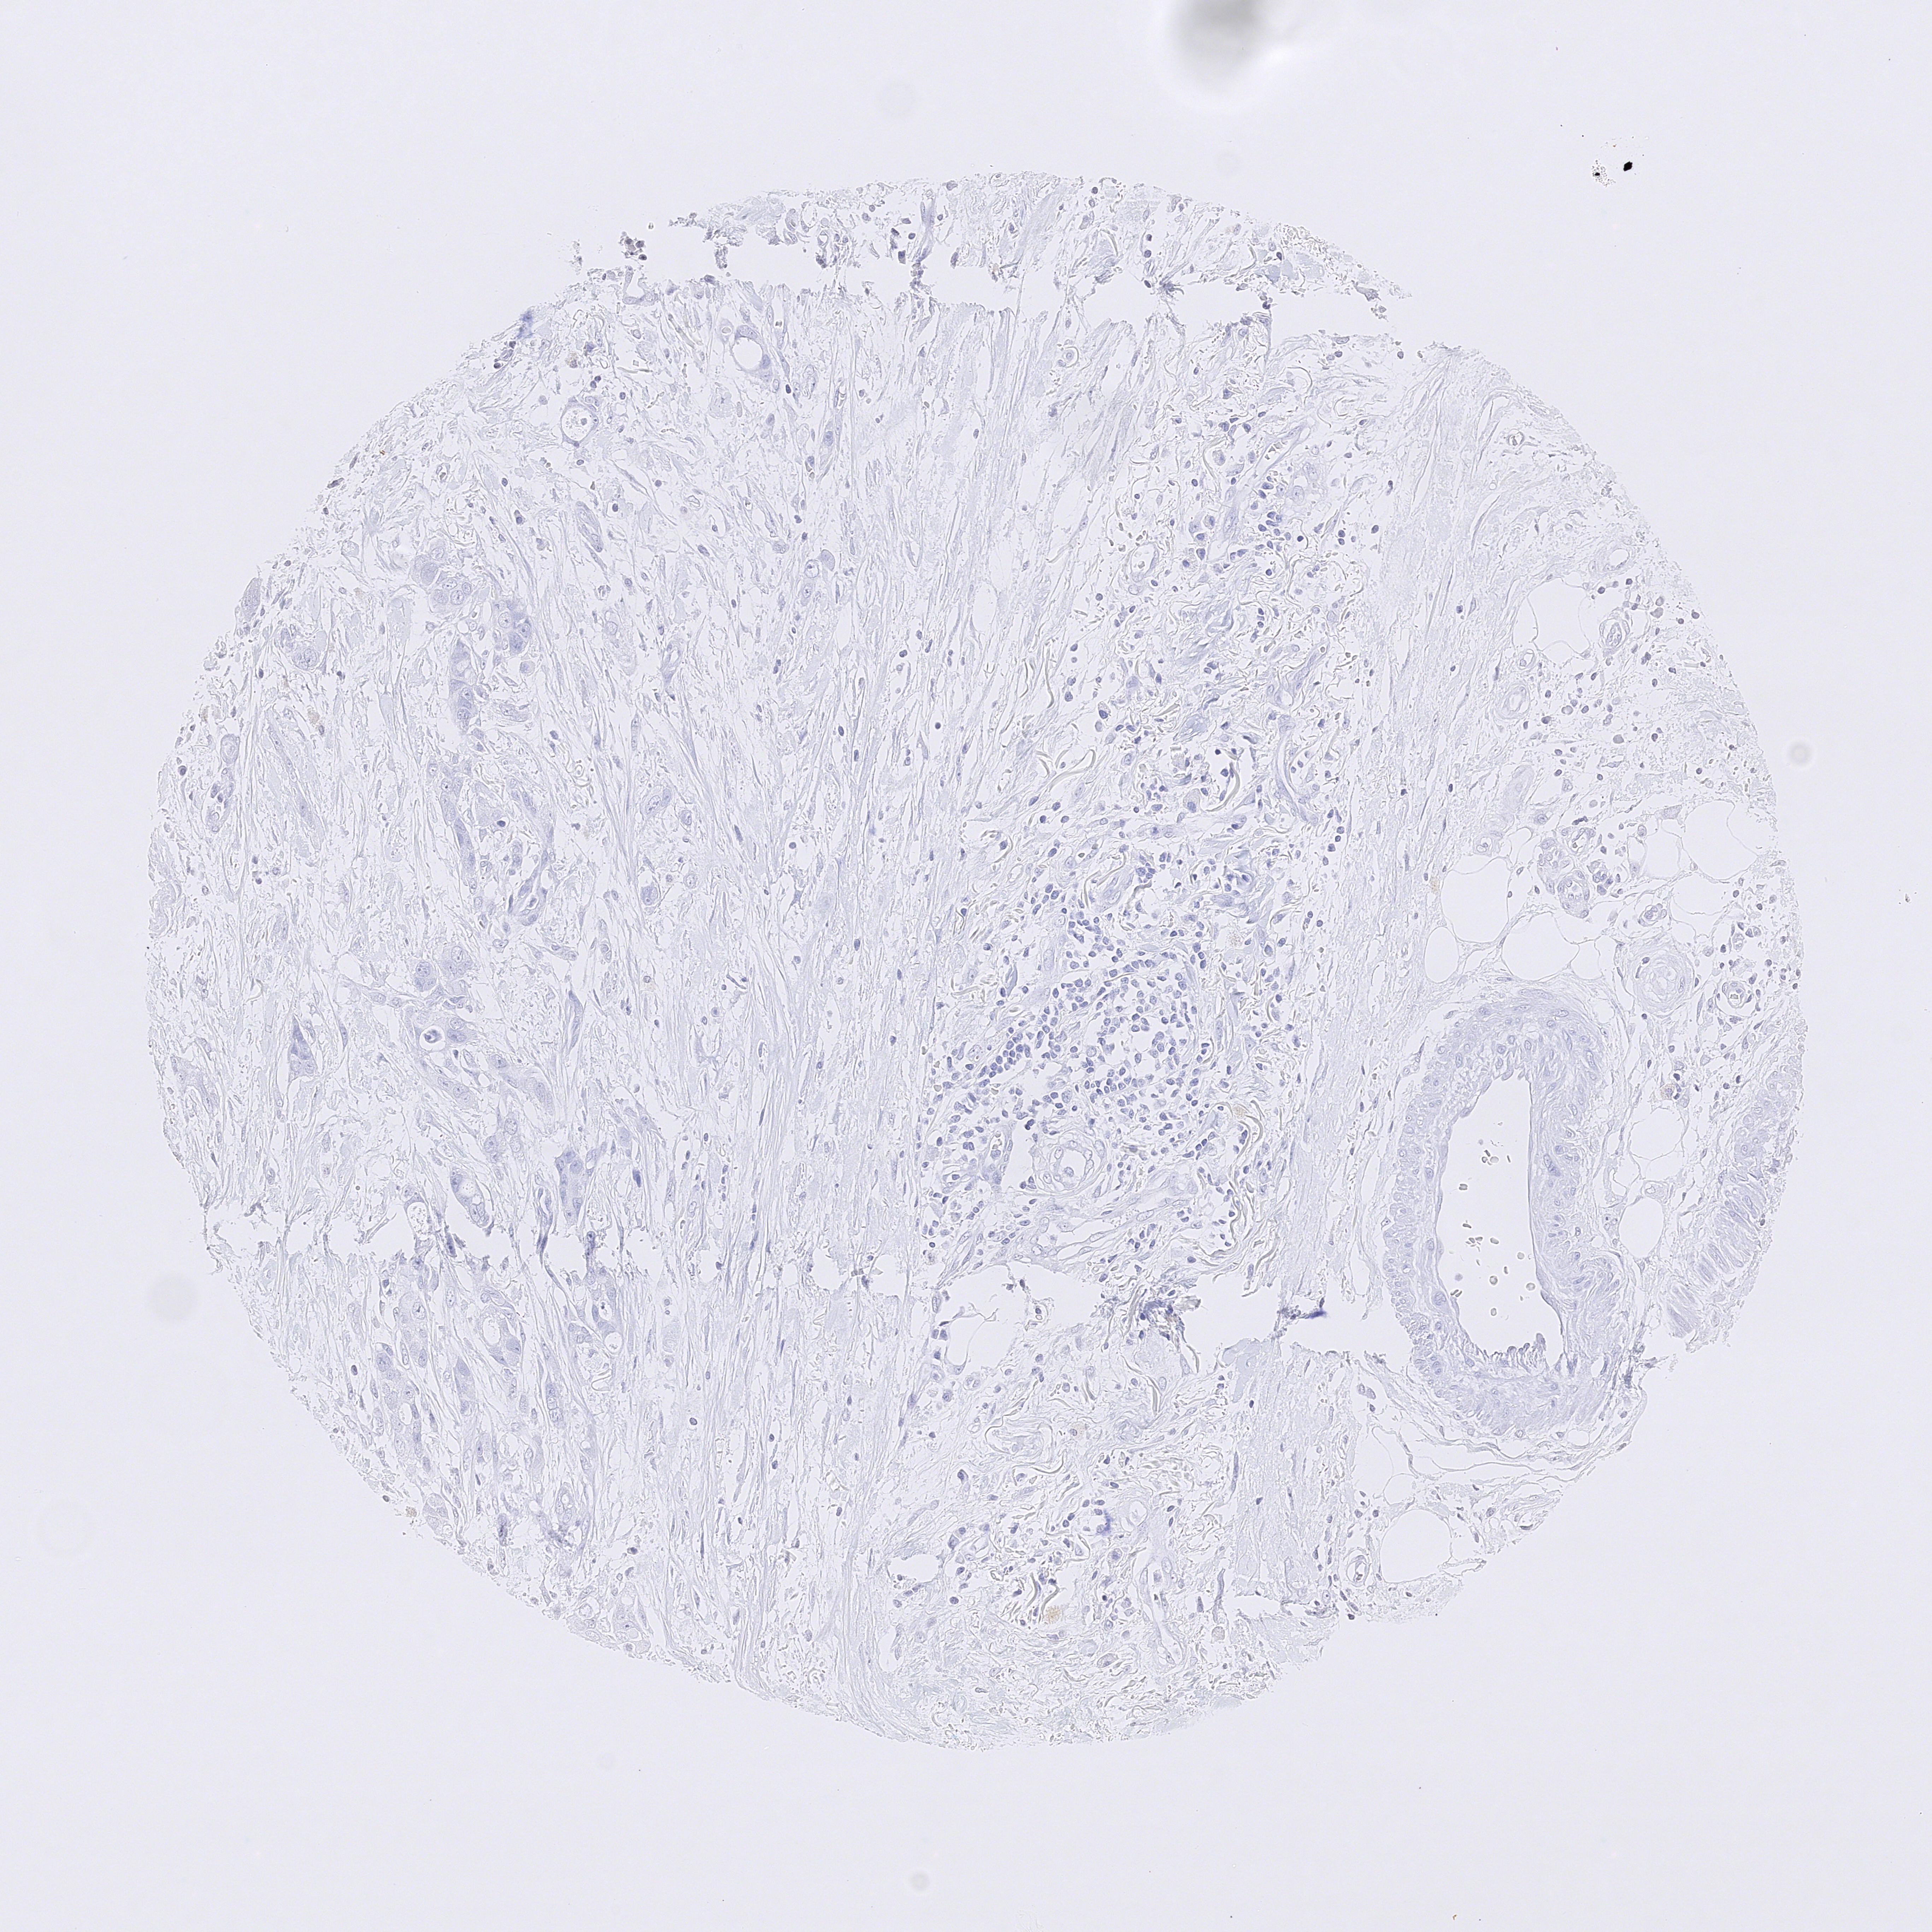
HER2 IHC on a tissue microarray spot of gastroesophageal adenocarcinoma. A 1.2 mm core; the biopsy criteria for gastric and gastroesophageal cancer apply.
HER2 score 0, defined as no membrane staining, or staining in fewer than 5 tumor cells. The result is negative.